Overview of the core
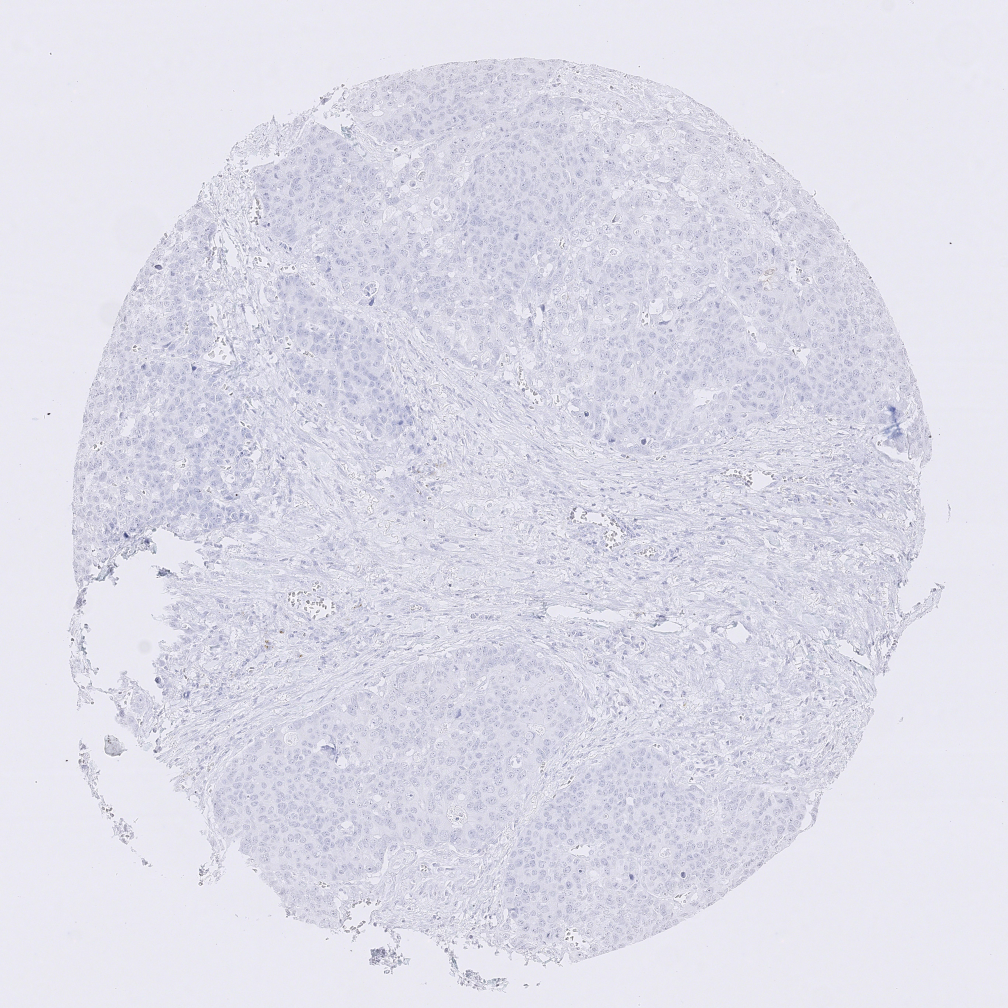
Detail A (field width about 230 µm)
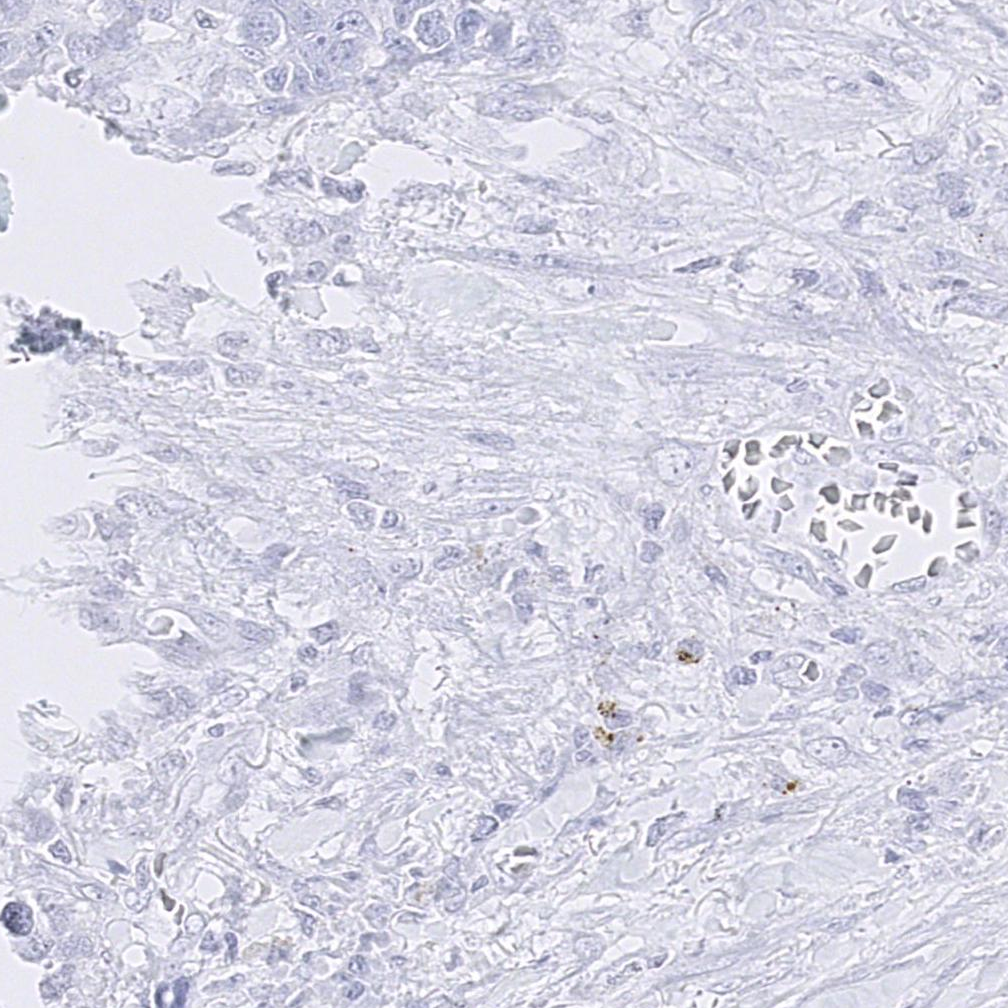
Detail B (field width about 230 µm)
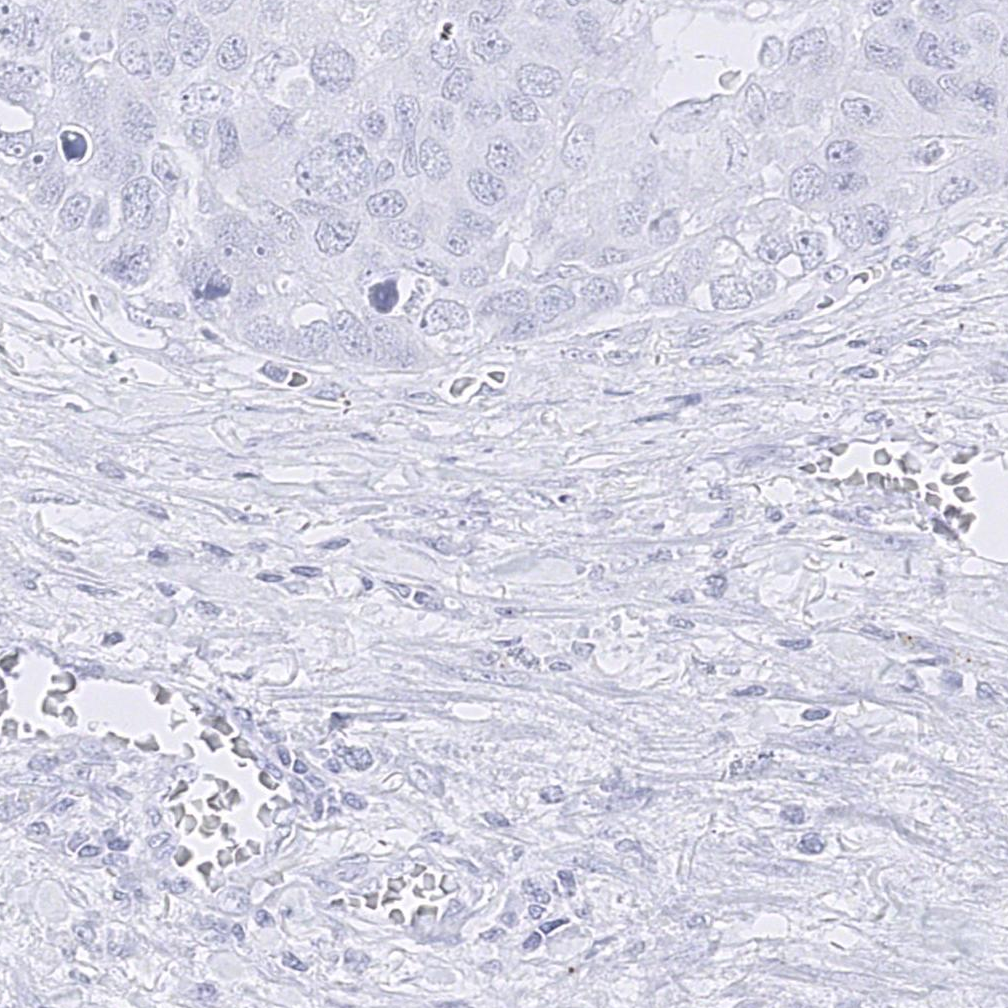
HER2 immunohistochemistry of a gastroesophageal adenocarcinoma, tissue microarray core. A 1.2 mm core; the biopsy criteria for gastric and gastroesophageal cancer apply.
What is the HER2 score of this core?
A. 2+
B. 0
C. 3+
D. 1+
B. 0